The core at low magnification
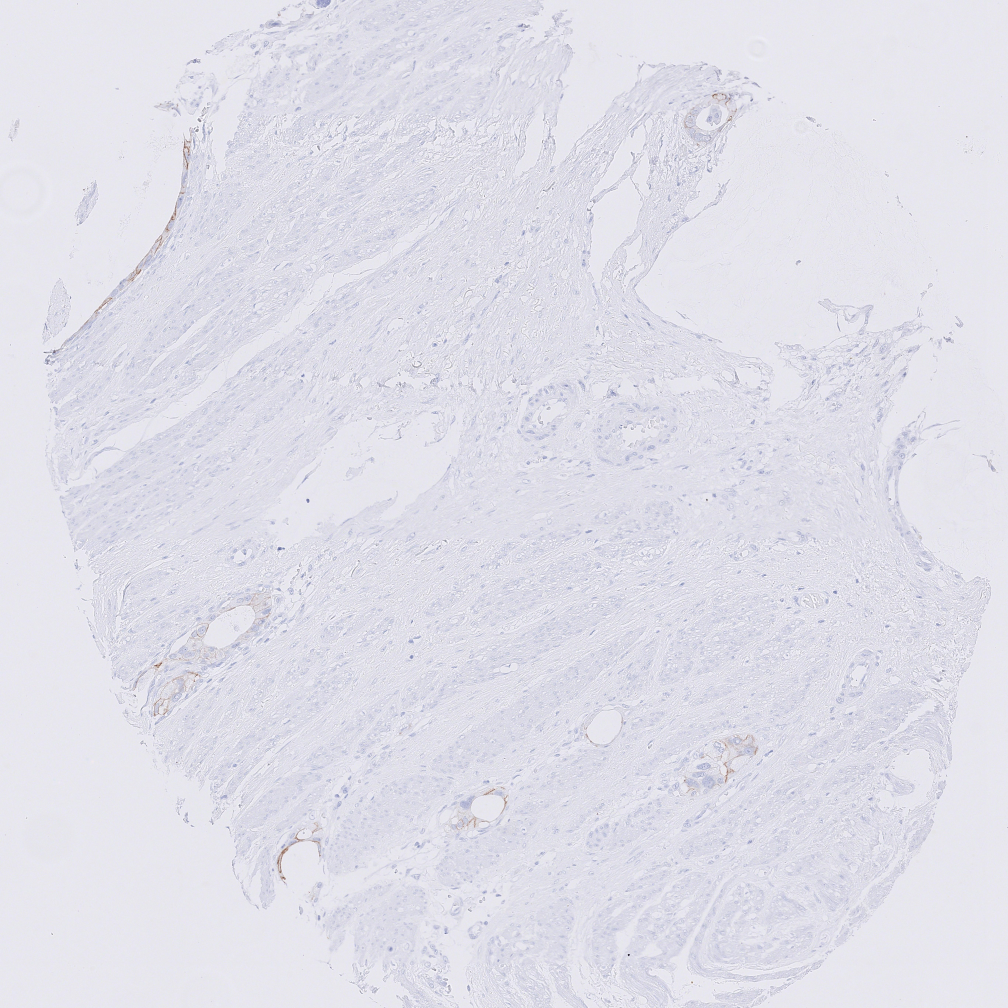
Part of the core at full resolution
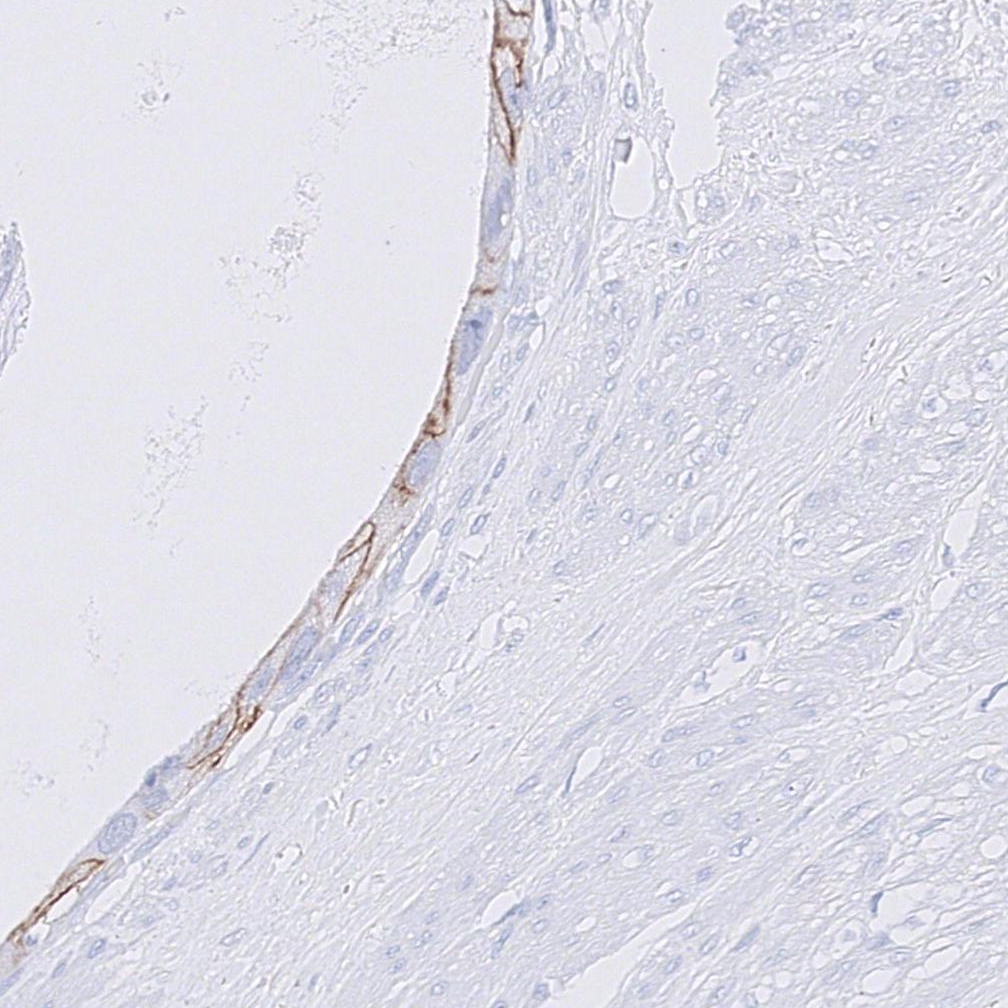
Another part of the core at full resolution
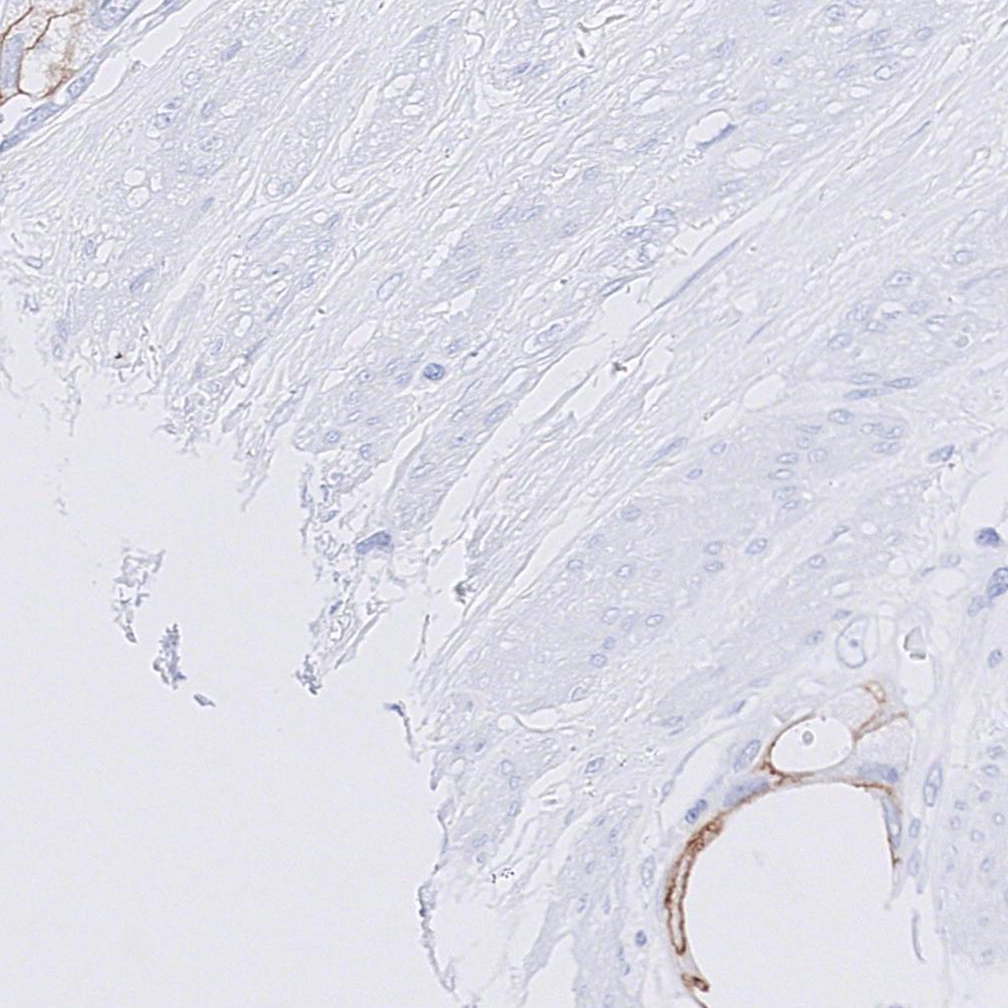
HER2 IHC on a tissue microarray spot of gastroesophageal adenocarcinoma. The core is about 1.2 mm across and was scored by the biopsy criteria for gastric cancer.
Positive for HER2 by immunohistochemistry (score 3+).